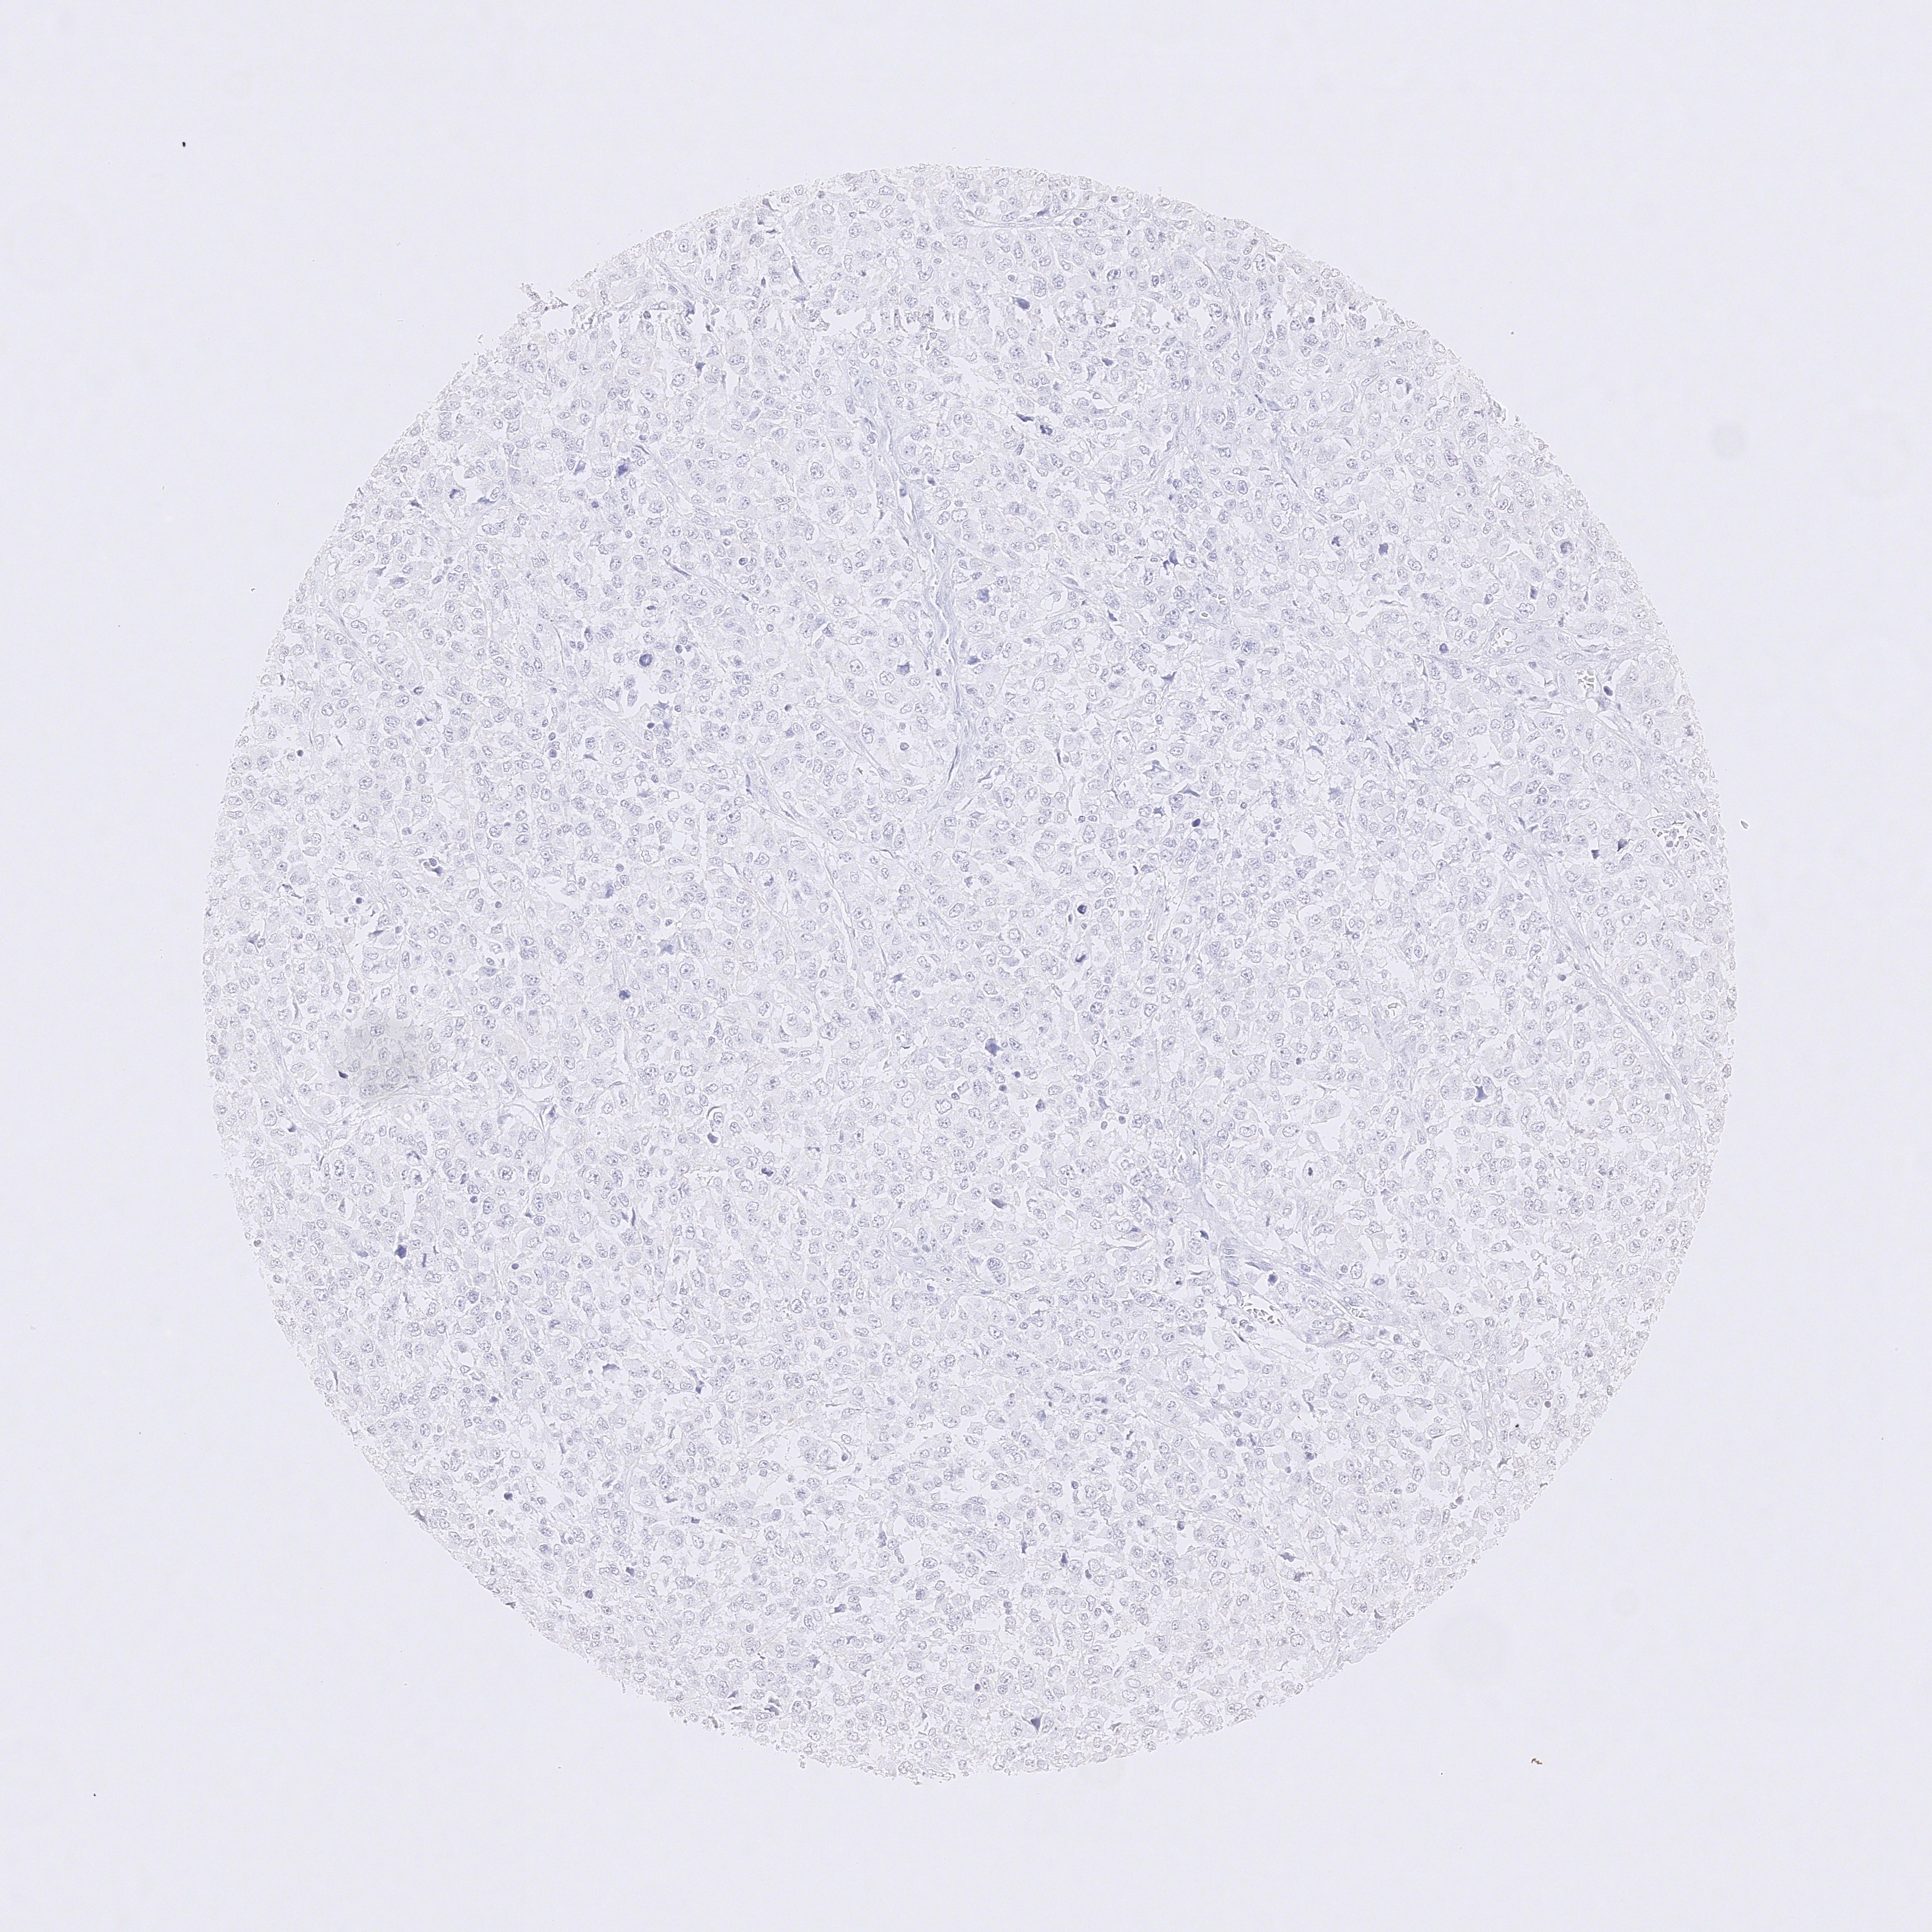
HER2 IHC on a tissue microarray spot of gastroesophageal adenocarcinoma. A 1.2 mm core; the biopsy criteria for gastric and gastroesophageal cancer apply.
HER2 IHC score 0, defined as no membrane staining, or staining in fewer than 5 tumor cells. The result is negative.